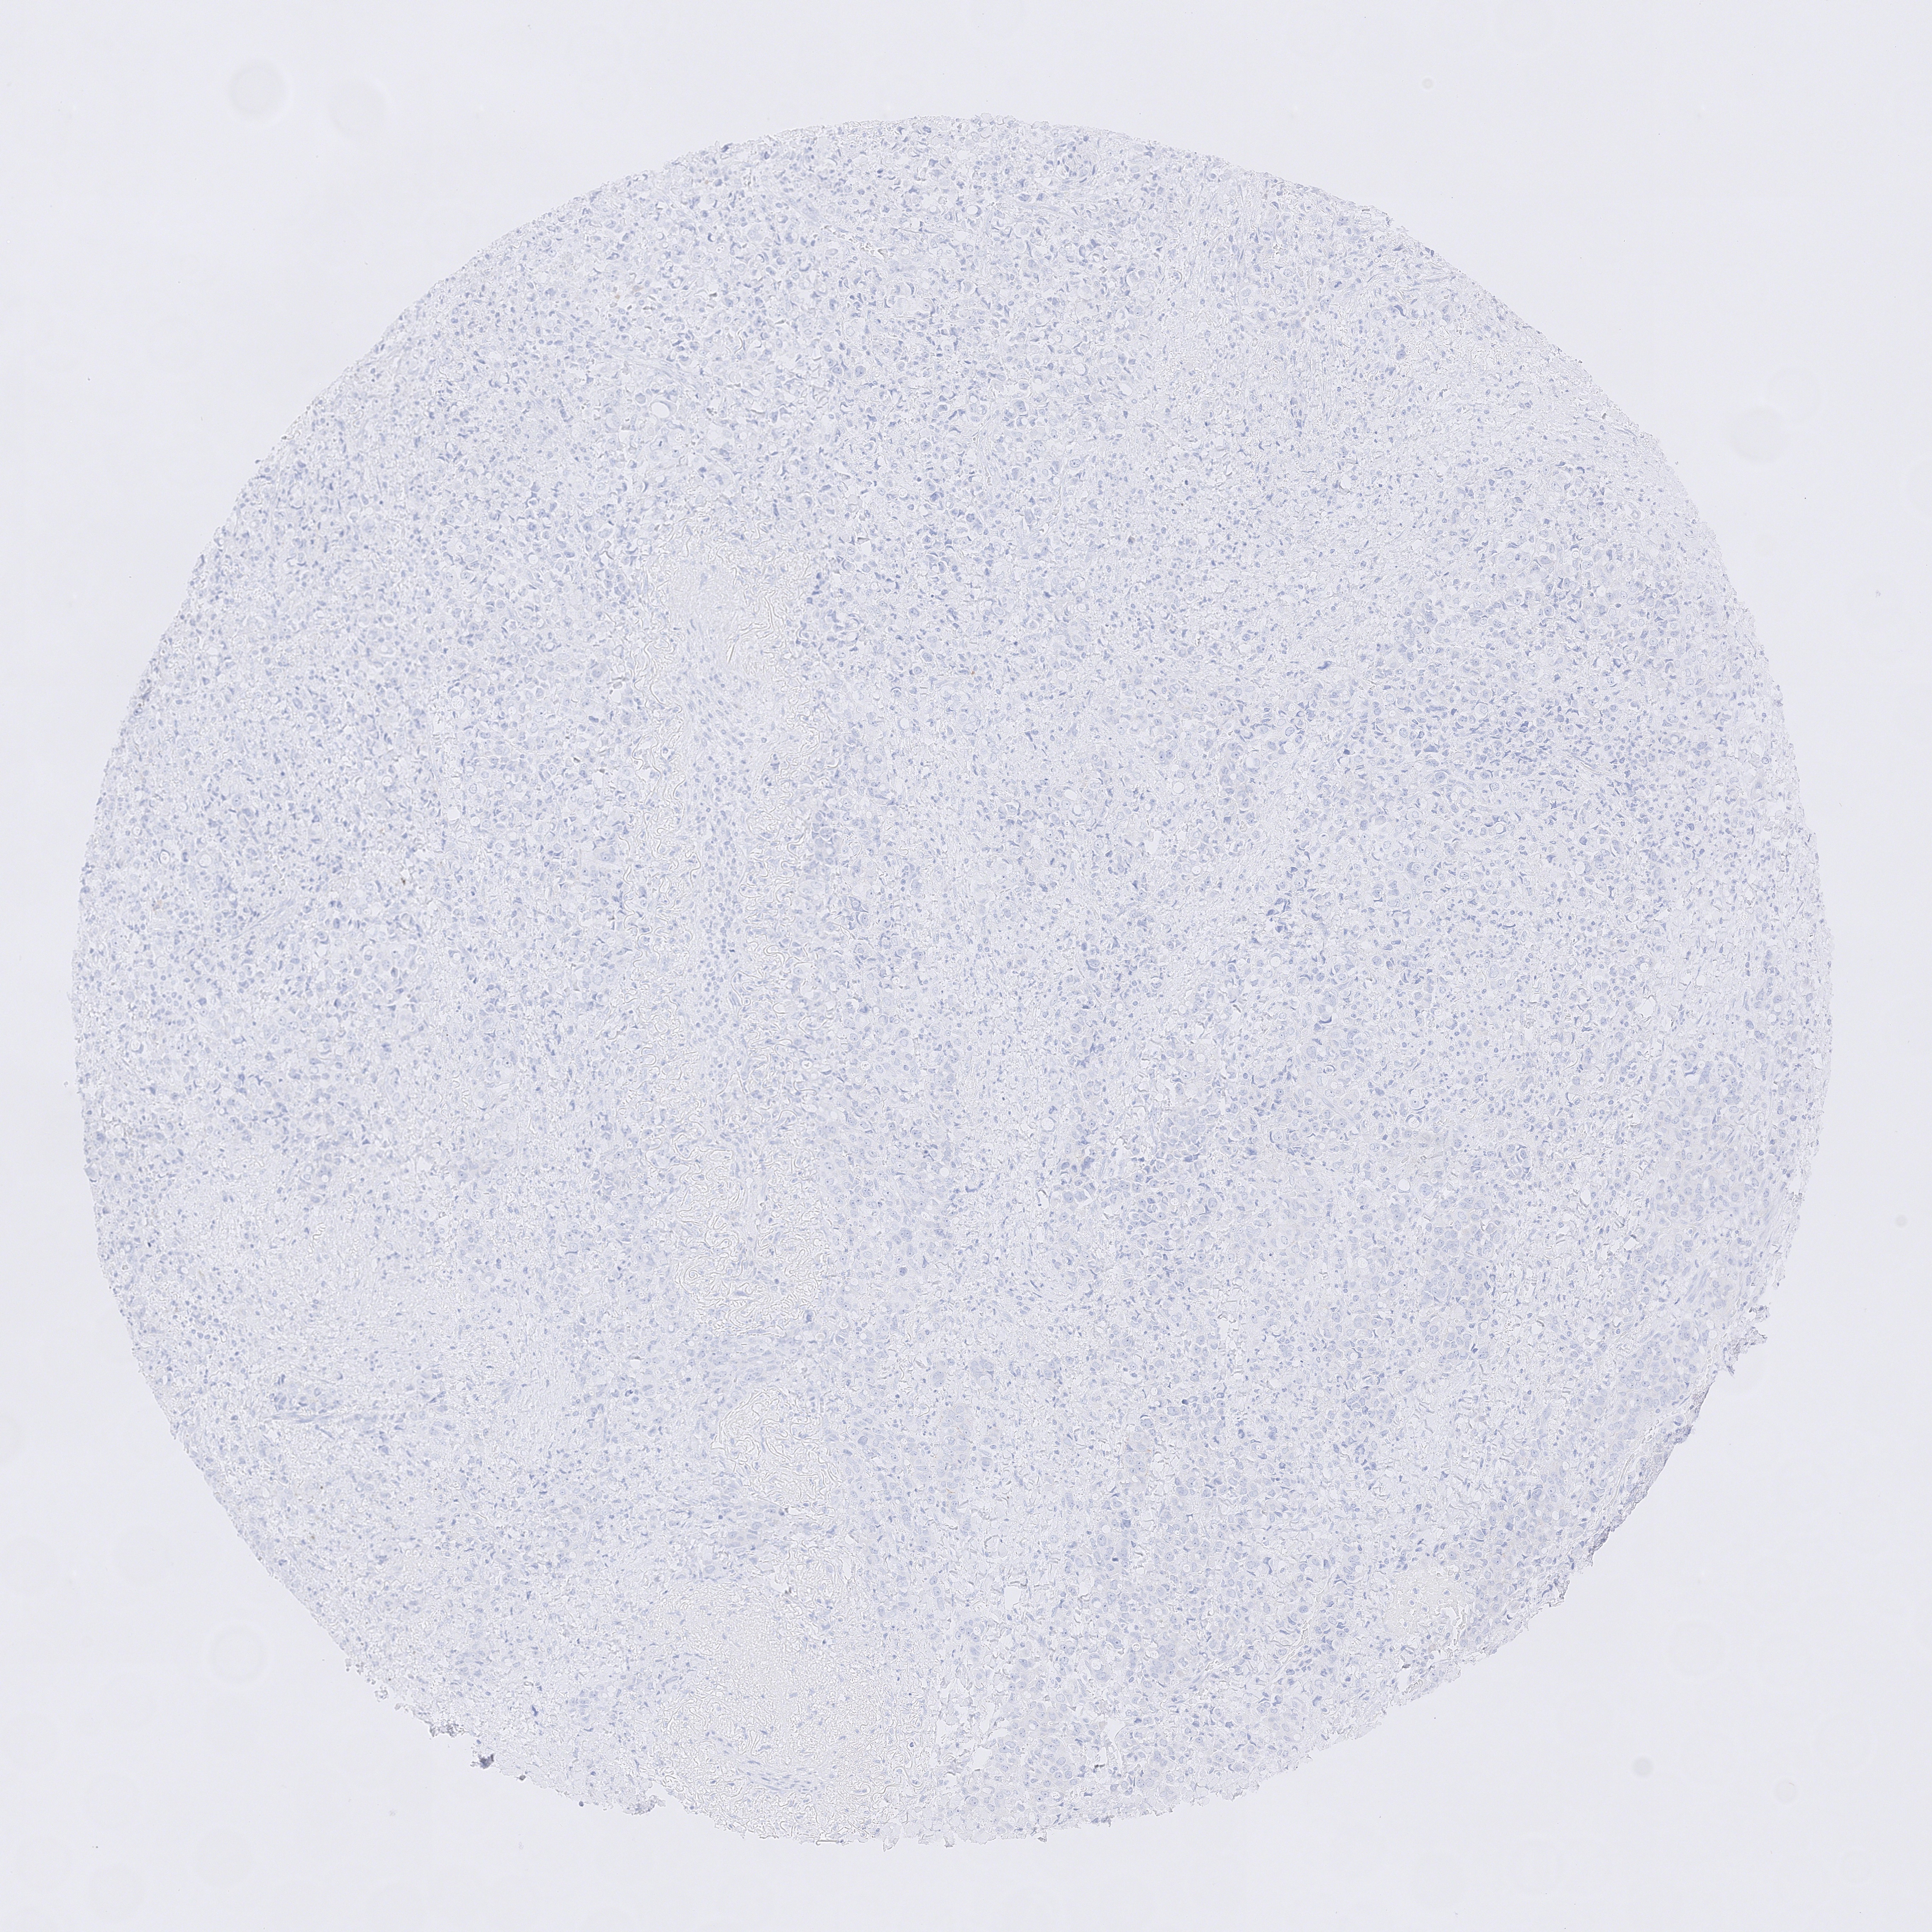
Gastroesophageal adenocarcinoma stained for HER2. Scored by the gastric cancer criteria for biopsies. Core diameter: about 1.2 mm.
HER2 status: negative